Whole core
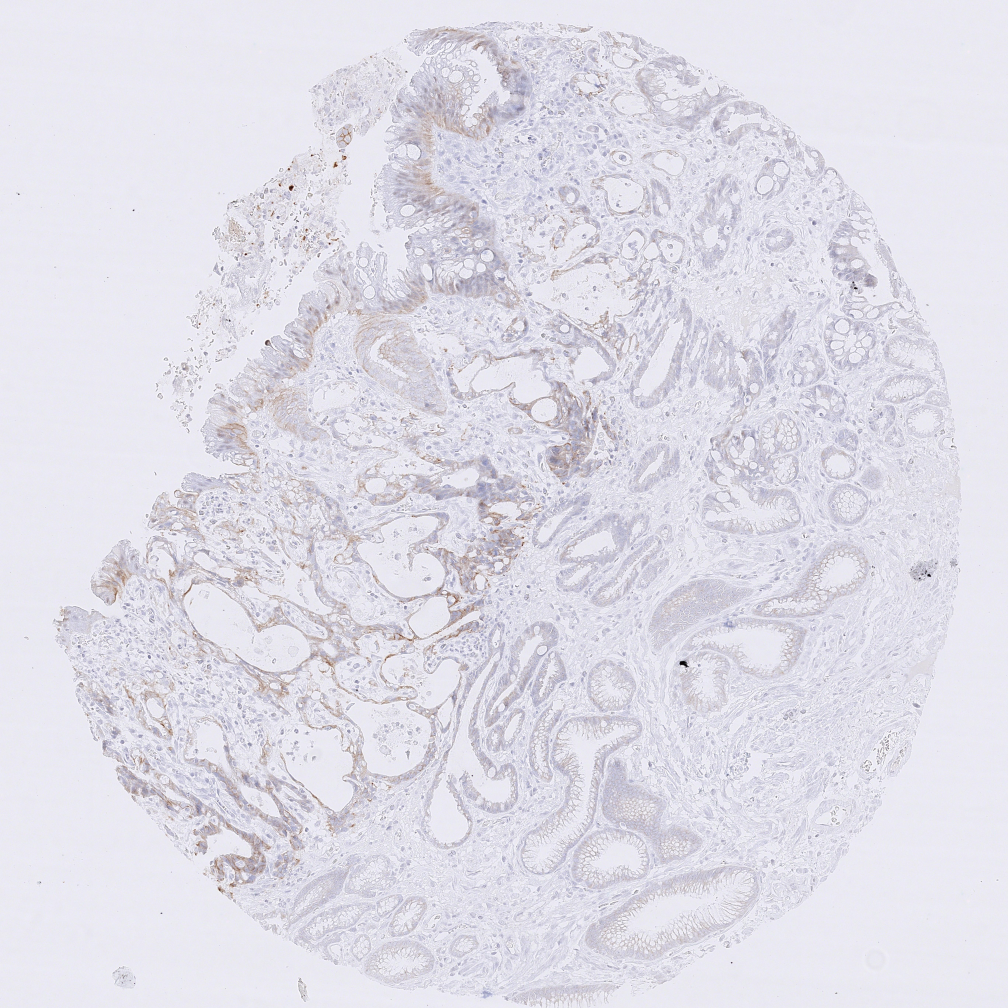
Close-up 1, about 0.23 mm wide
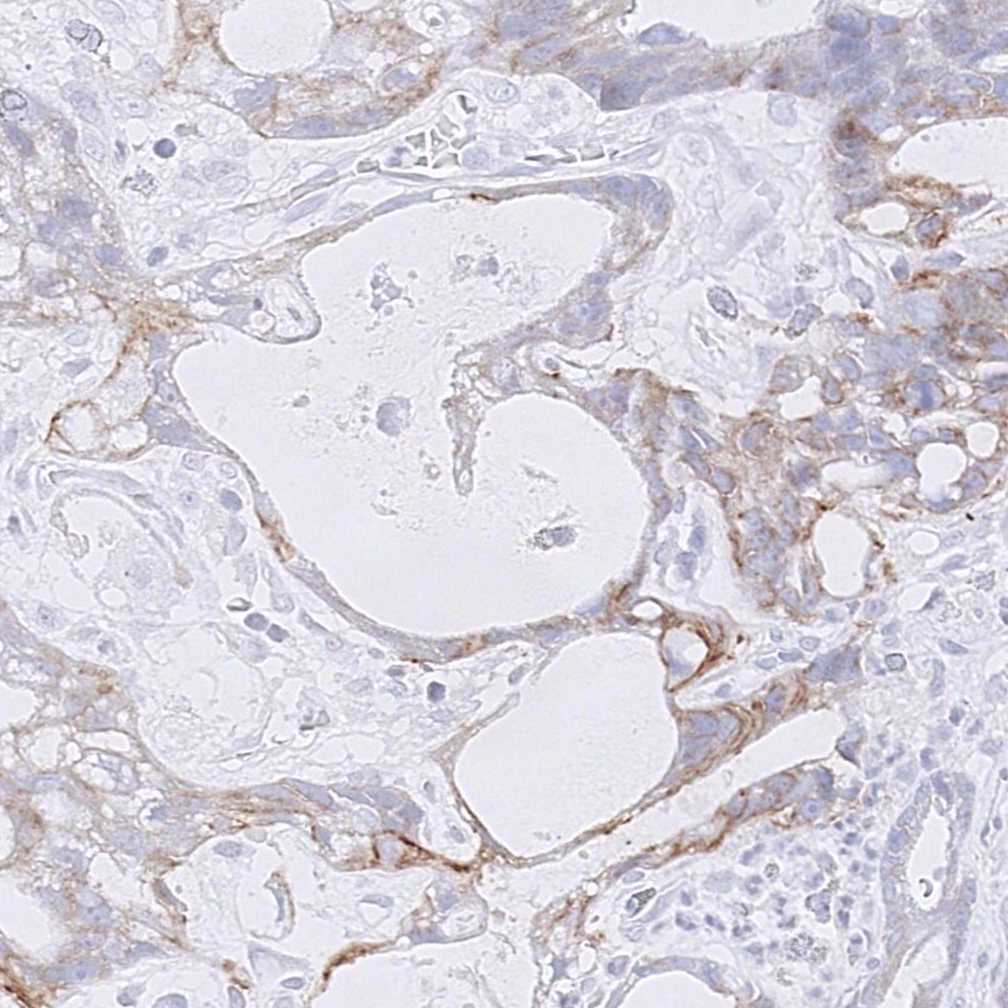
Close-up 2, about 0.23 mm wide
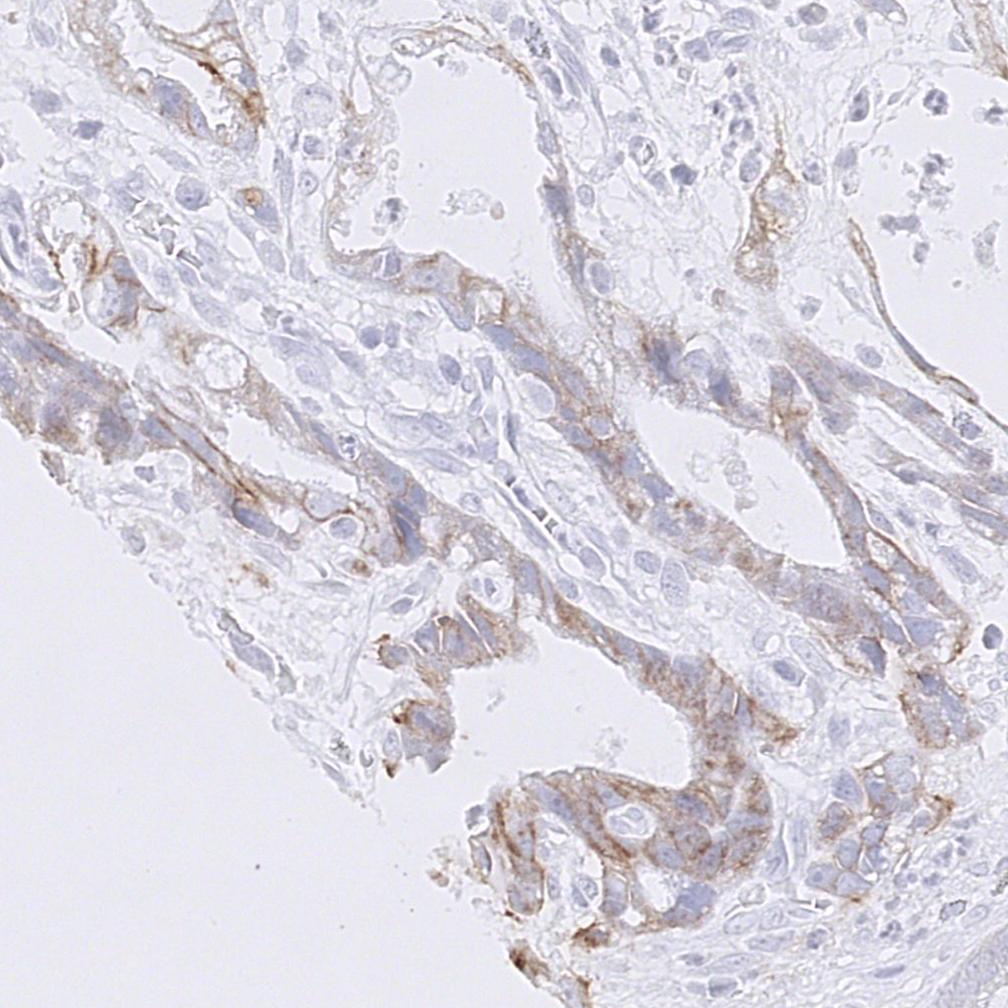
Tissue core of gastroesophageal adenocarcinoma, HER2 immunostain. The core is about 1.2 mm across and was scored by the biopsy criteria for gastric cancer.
HER2 IHC score: 1+ (negative).